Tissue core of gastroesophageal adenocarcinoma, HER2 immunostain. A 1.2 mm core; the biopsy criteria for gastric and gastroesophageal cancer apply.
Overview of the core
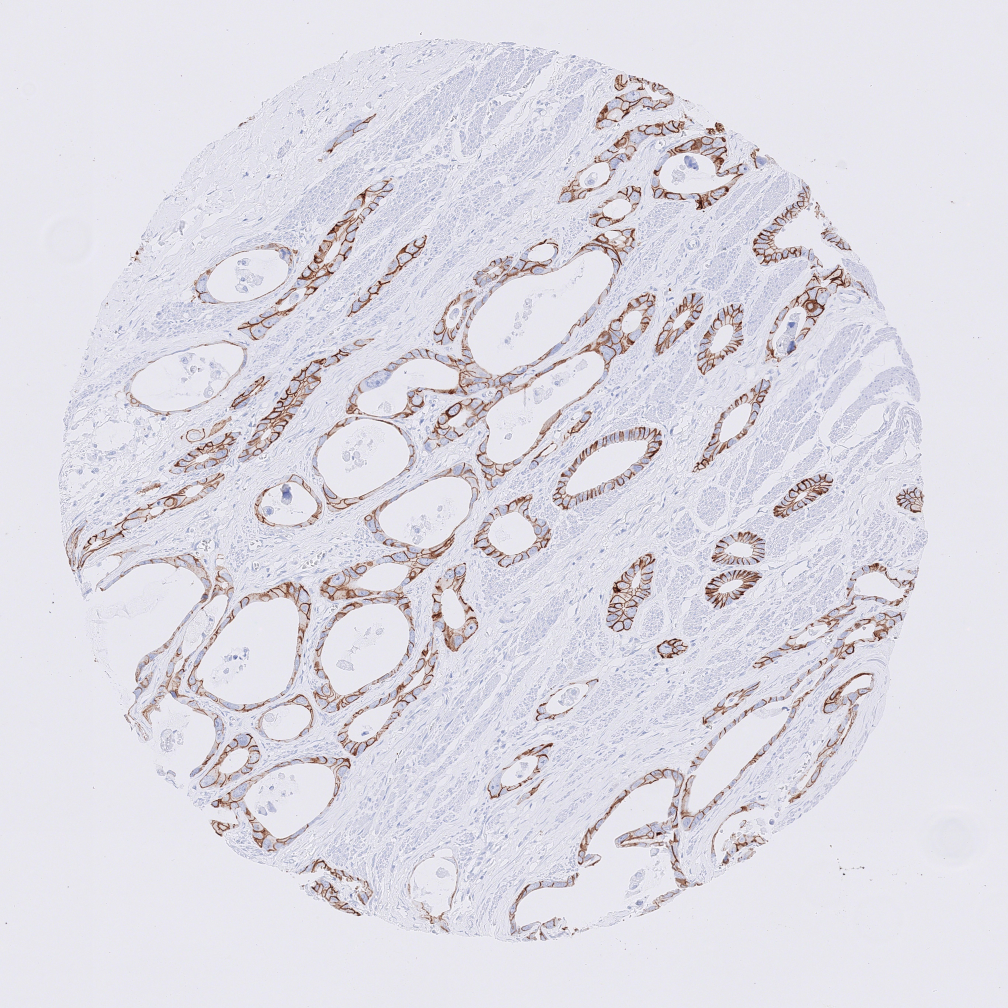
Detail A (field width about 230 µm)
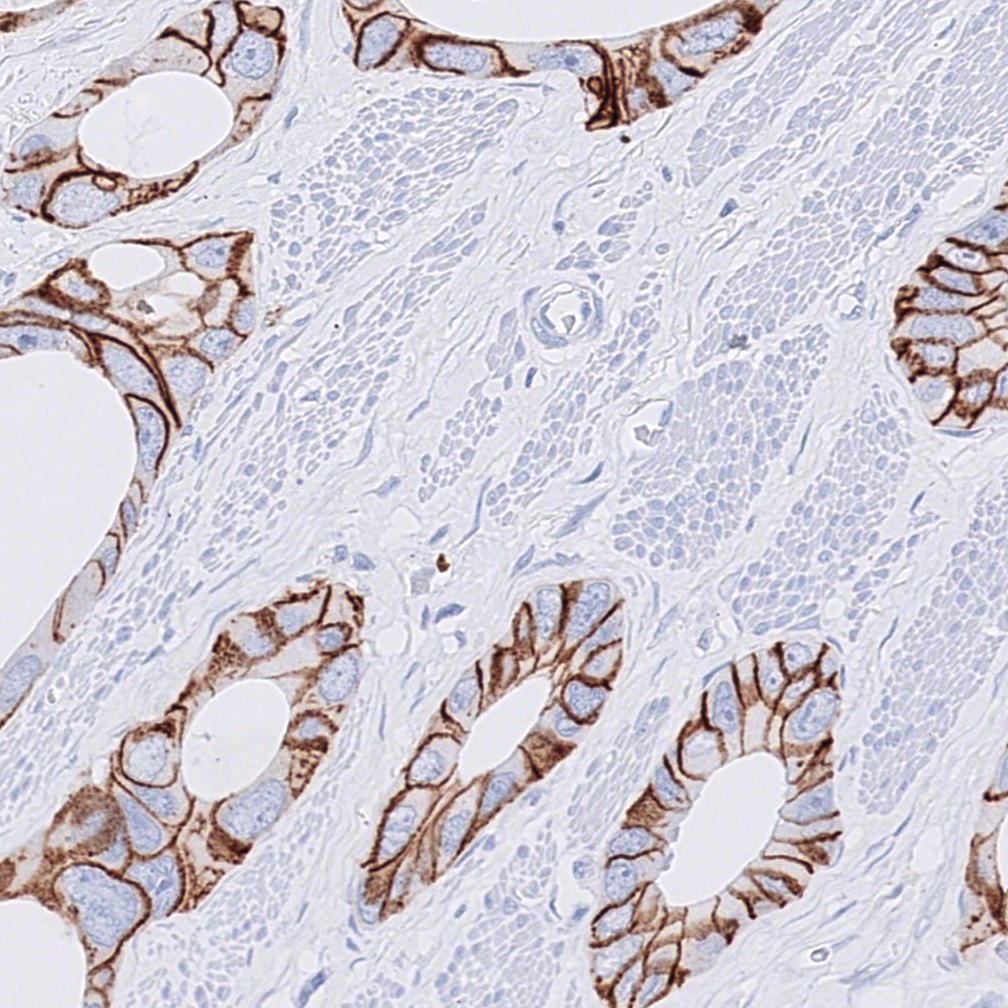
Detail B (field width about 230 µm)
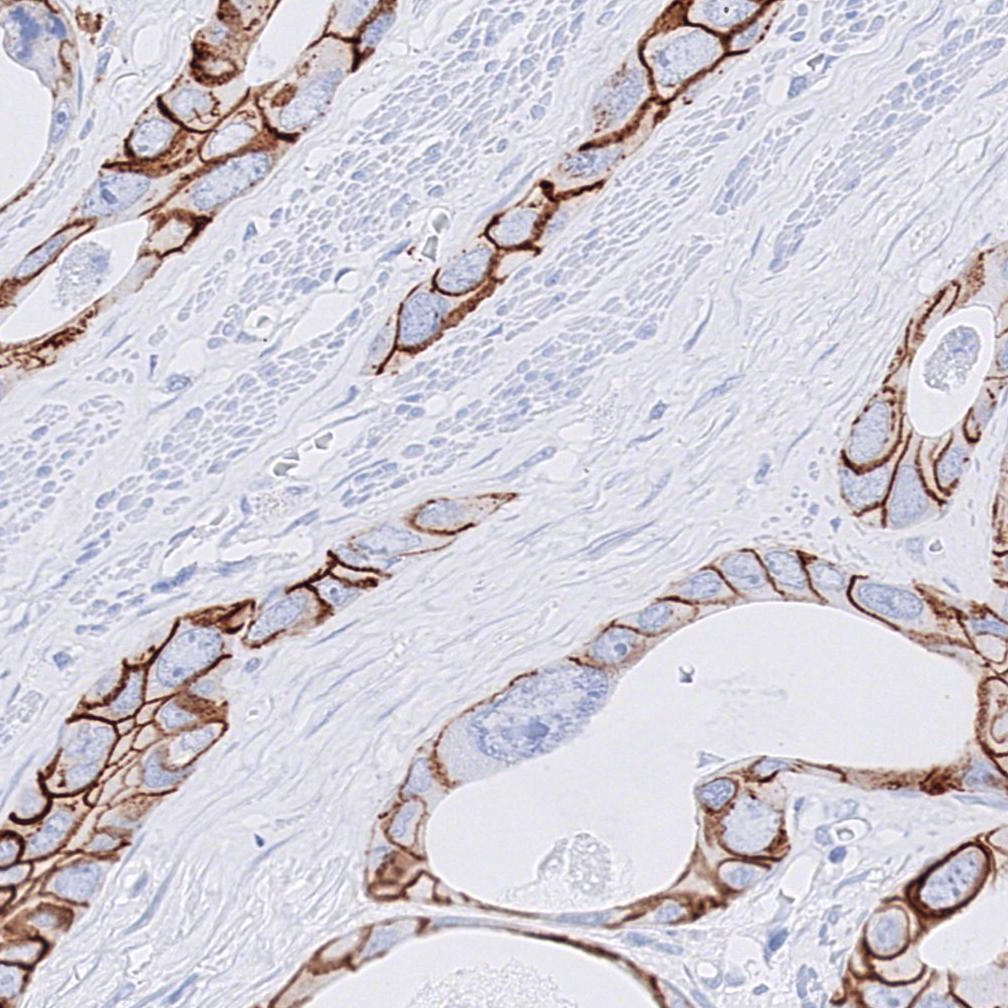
HER2 score: 3+, positive. This score means strong complete, basolateral or lateral membrane staining in a group of at least 5 tumor cells.